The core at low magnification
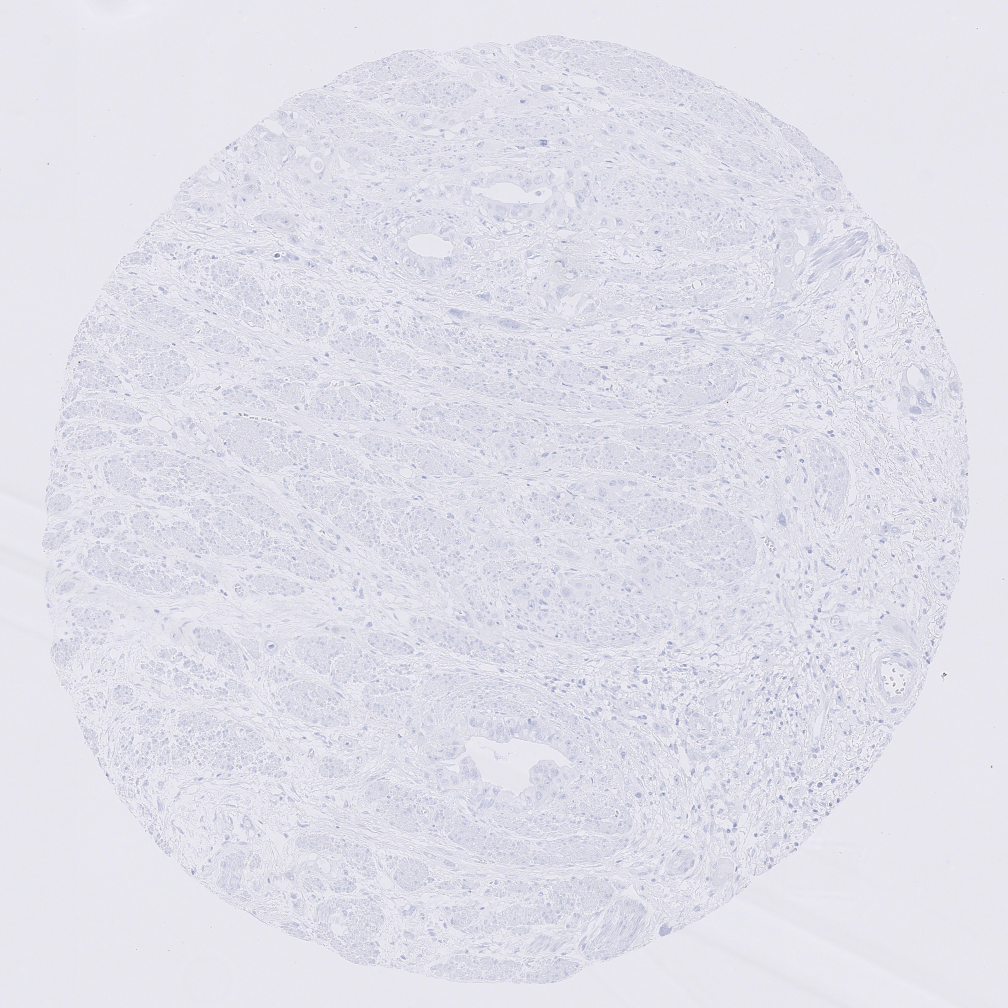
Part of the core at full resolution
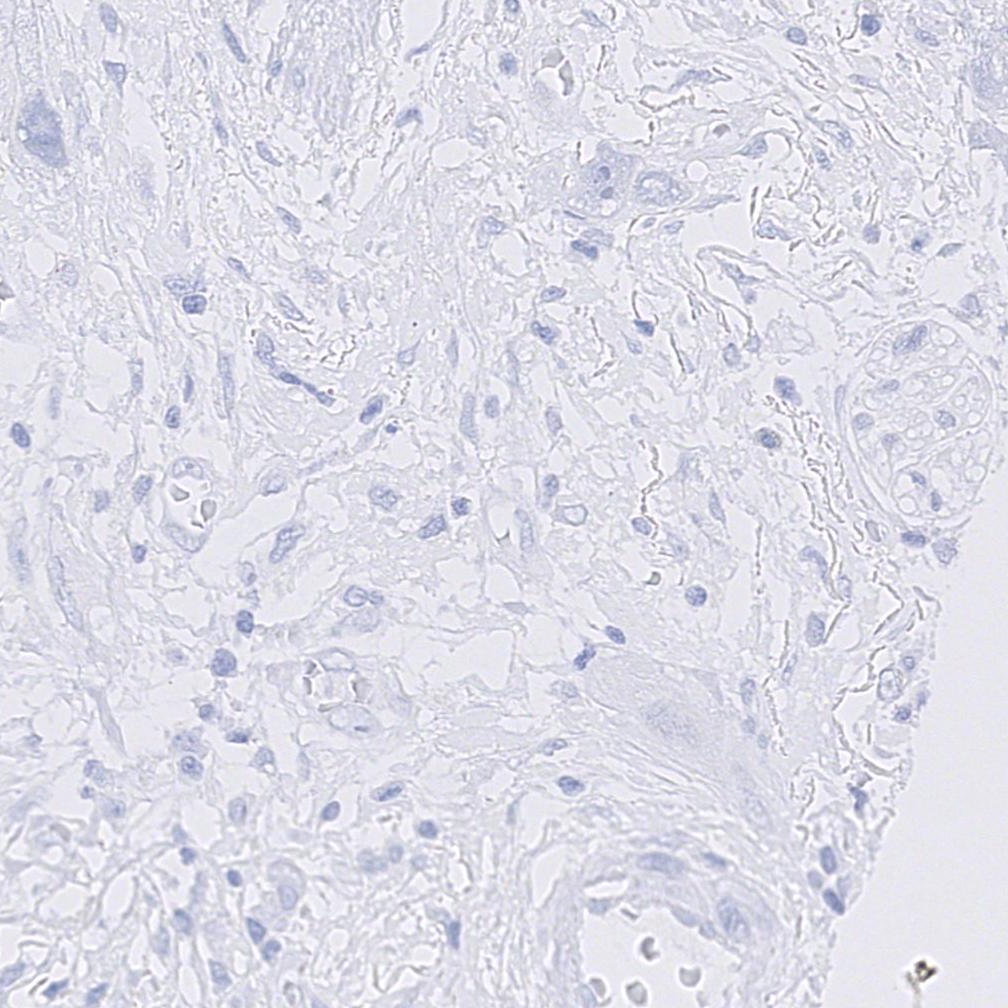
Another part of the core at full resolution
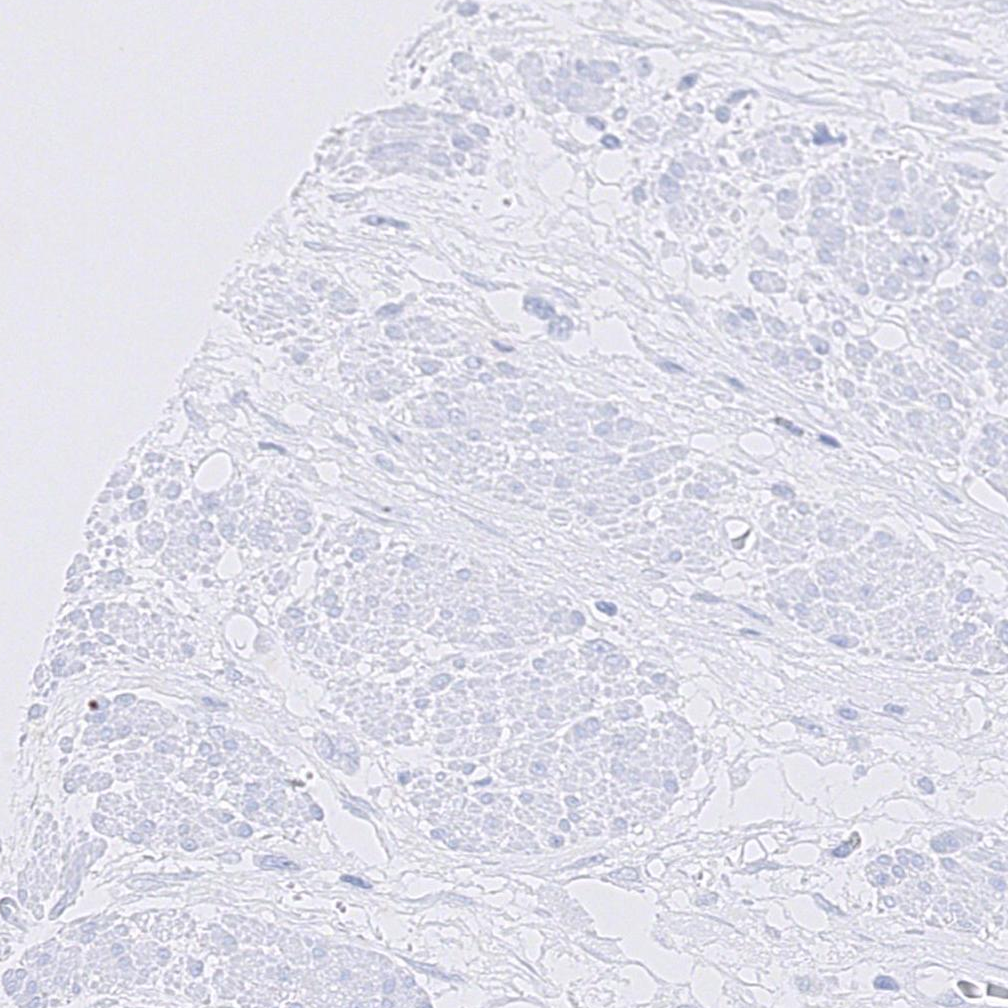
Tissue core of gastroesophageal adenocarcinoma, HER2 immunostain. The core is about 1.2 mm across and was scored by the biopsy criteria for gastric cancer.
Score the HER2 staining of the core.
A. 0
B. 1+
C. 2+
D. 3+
A. 0